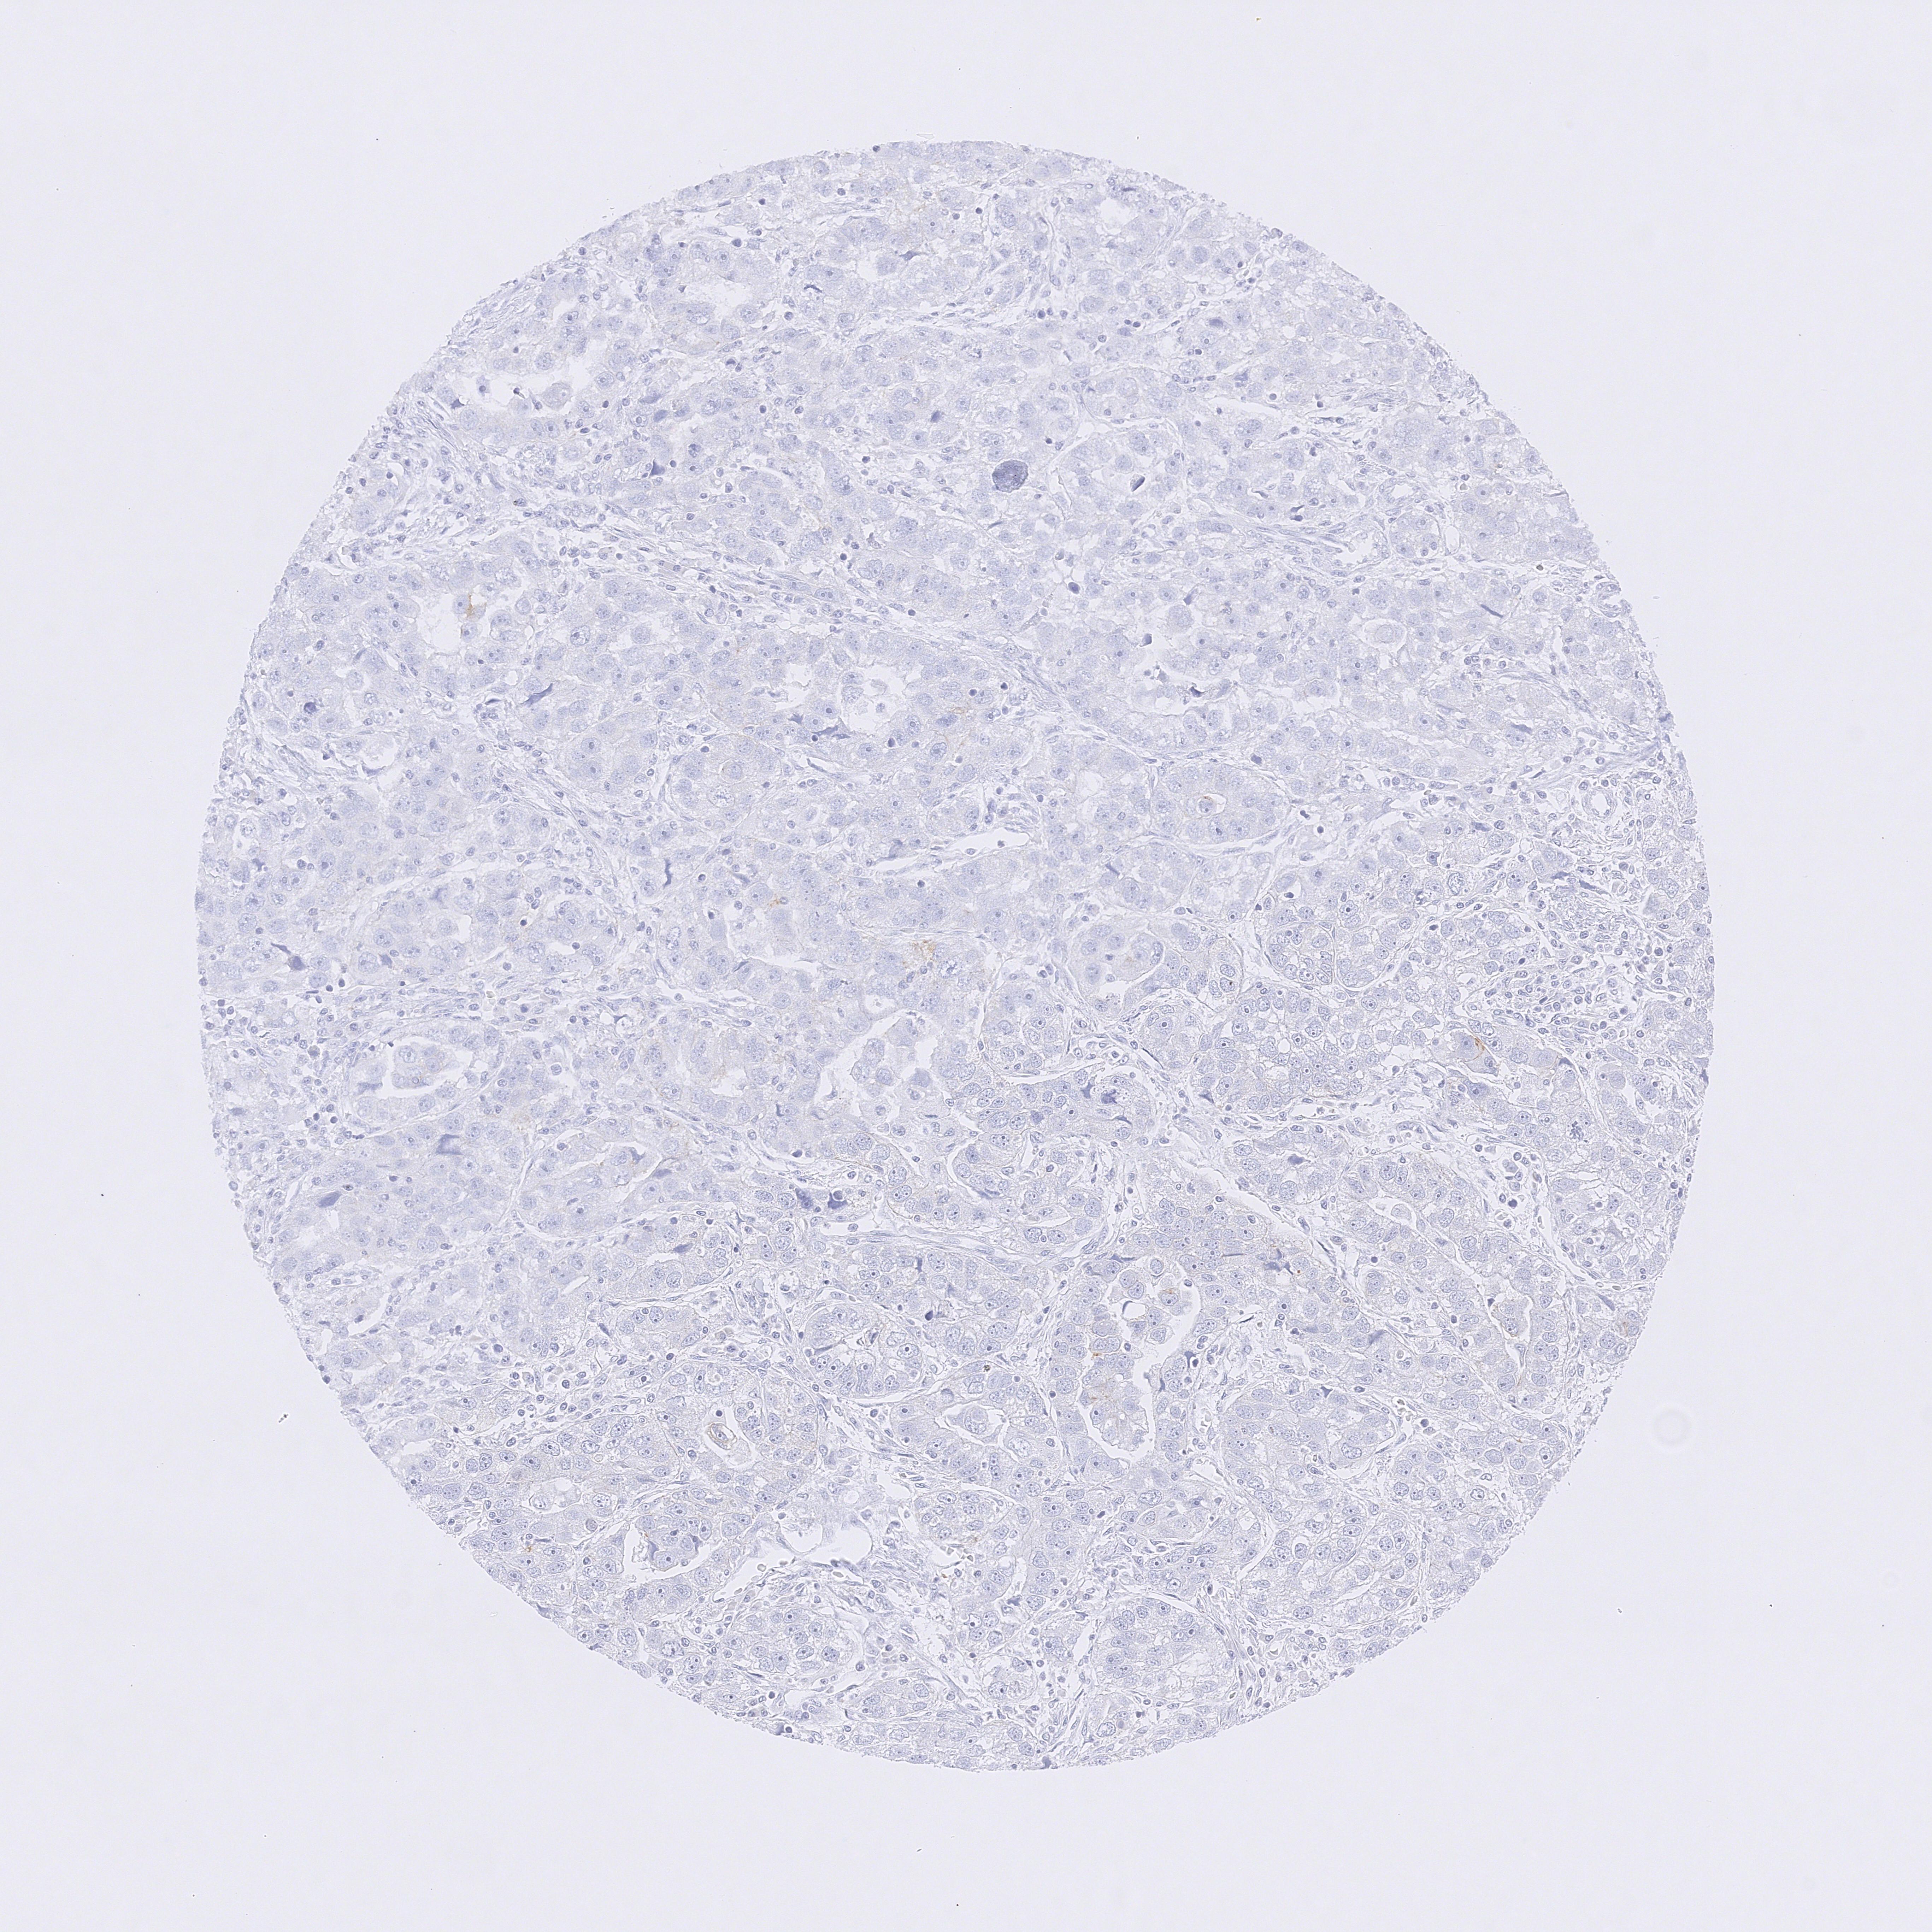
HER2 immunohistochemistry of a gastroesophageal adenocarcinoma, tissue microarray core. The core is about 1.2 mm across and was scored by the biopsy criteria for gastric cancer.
Score 0, which is negative.